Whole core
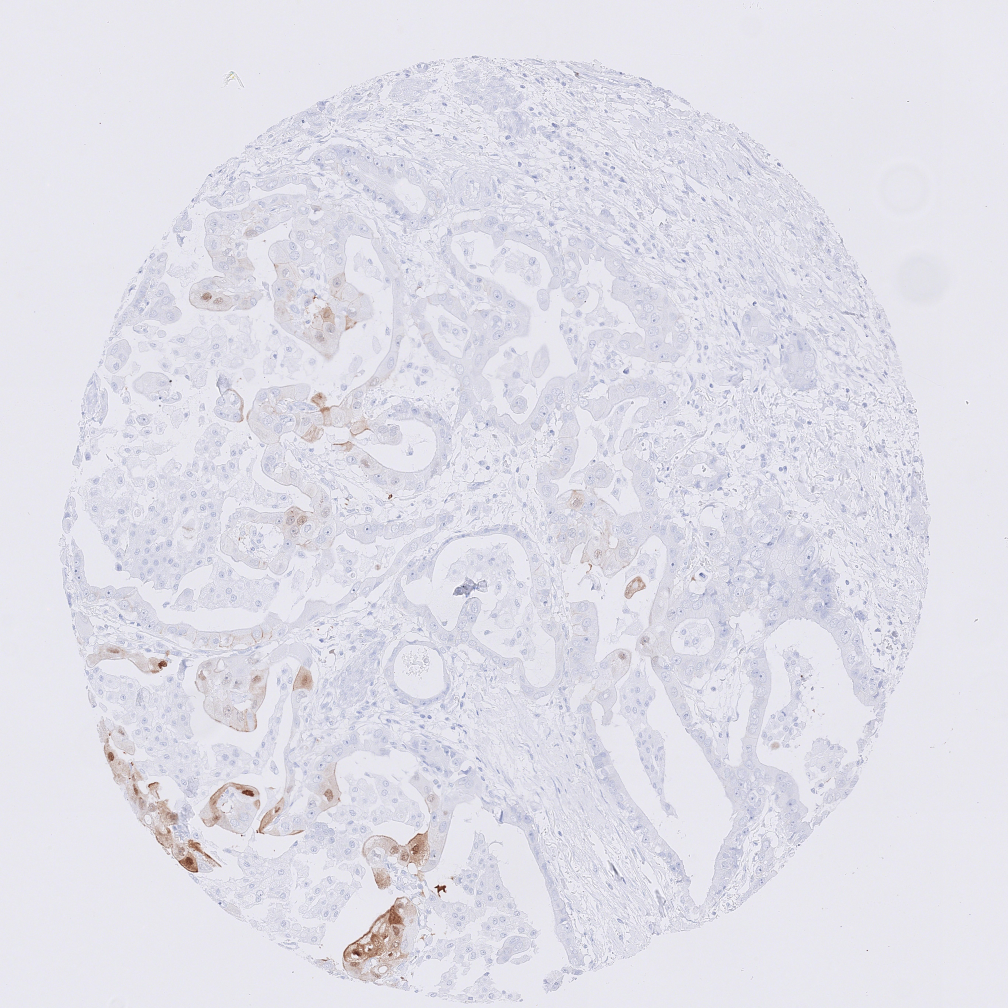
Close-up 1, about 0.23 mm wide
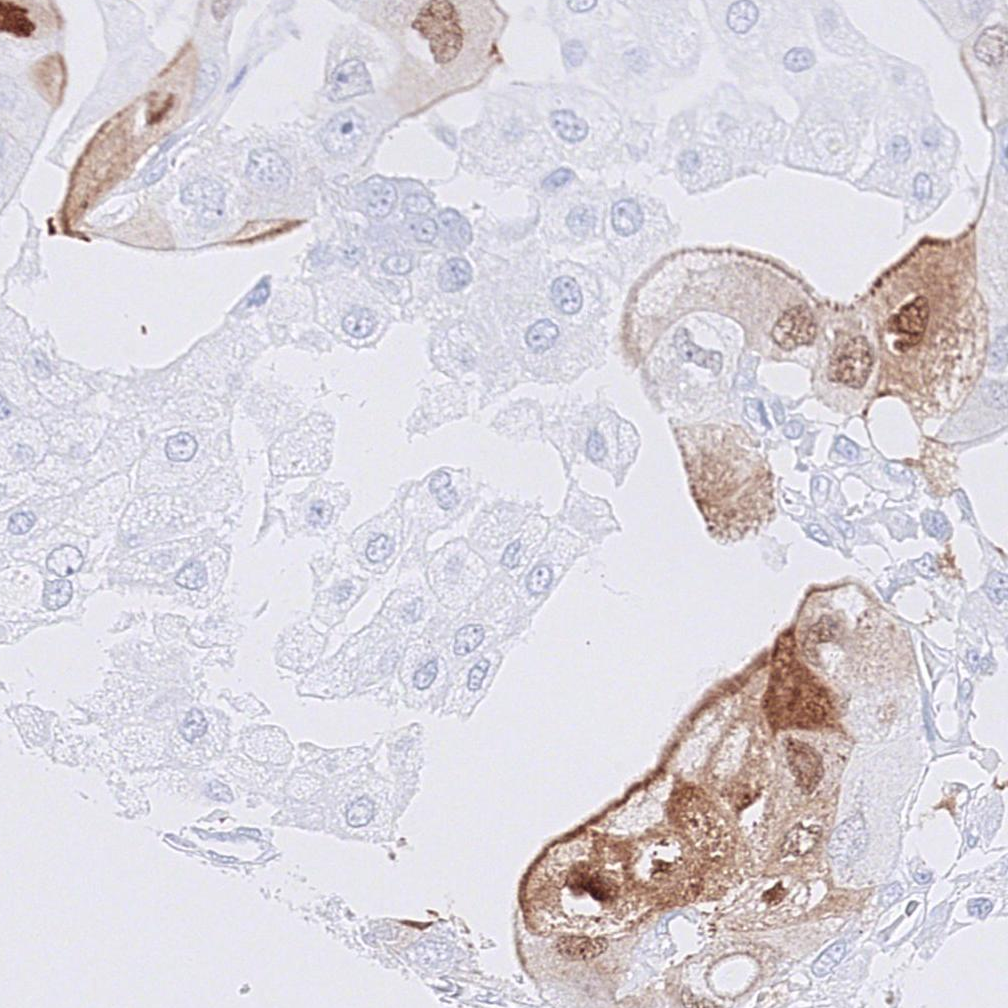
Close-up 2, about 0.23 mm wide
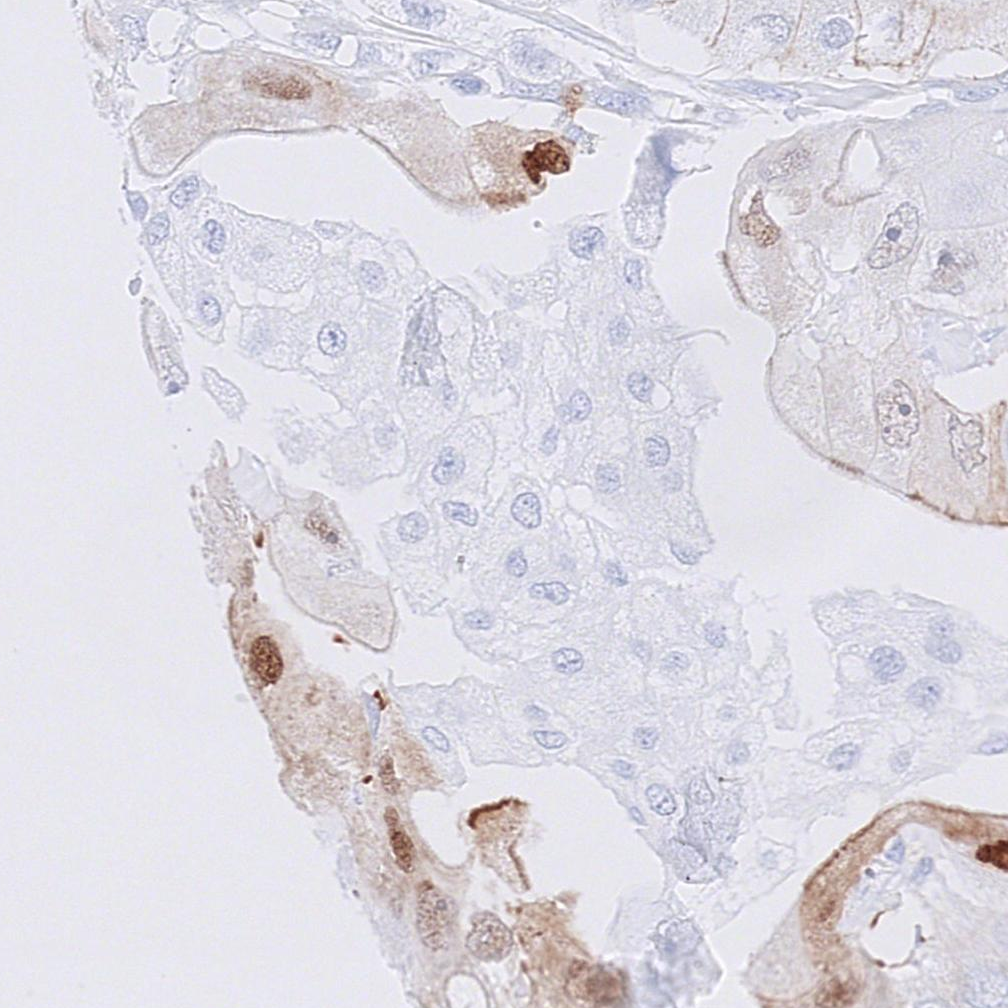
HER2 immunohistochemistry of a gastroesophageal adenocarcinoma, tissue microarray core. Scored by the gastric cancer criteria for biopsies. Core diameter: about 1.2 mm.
Score 1+, which is negative.